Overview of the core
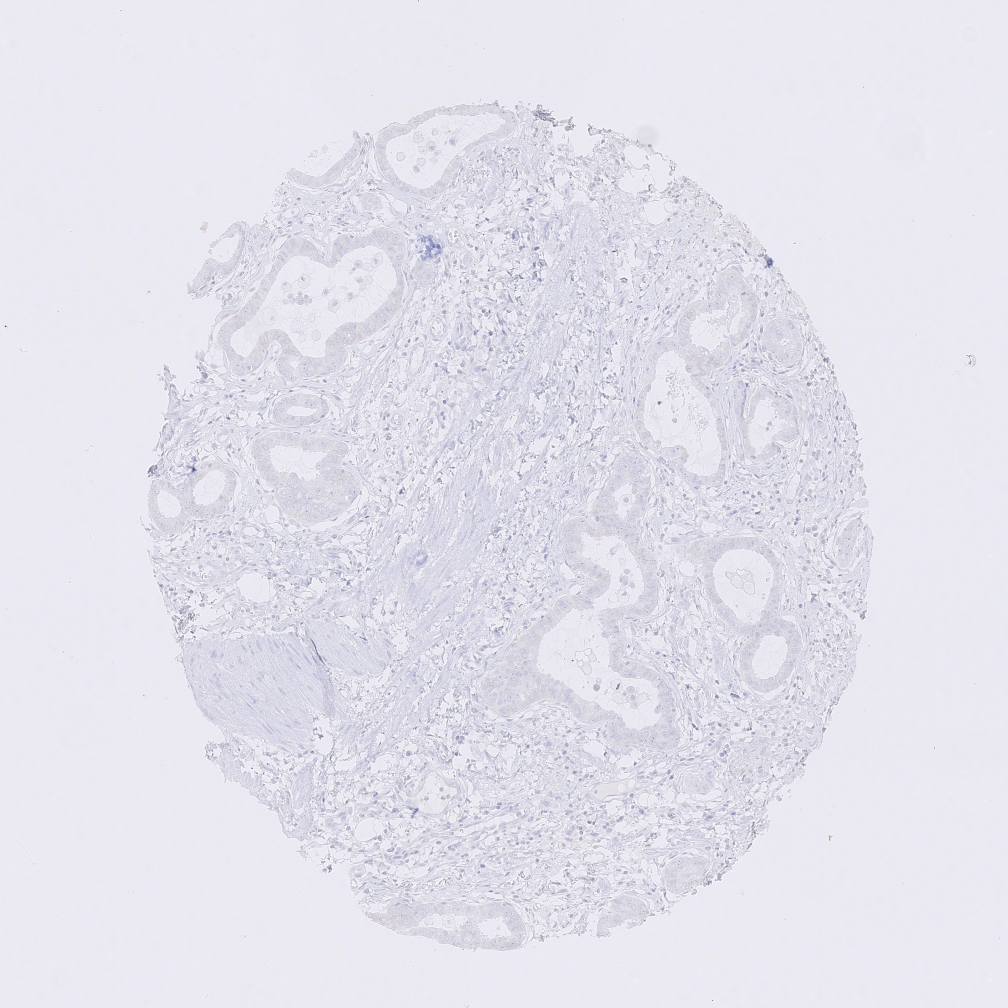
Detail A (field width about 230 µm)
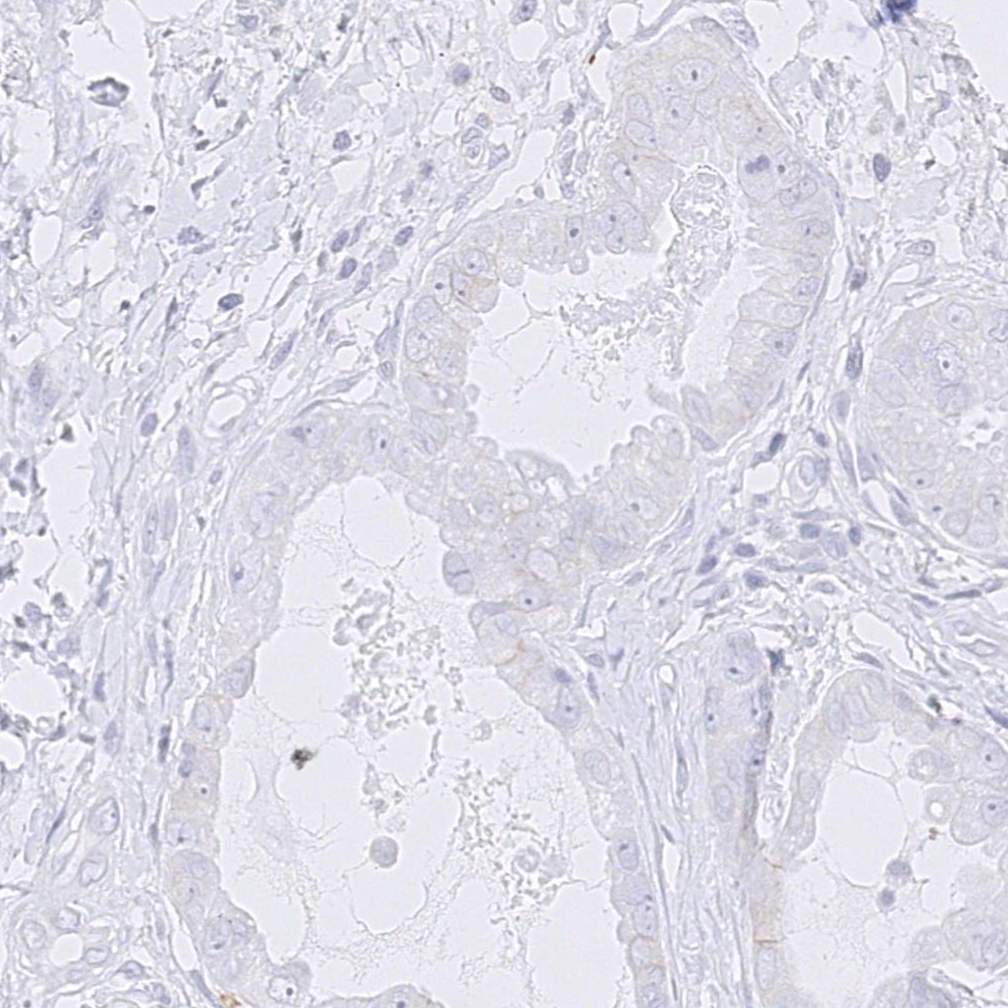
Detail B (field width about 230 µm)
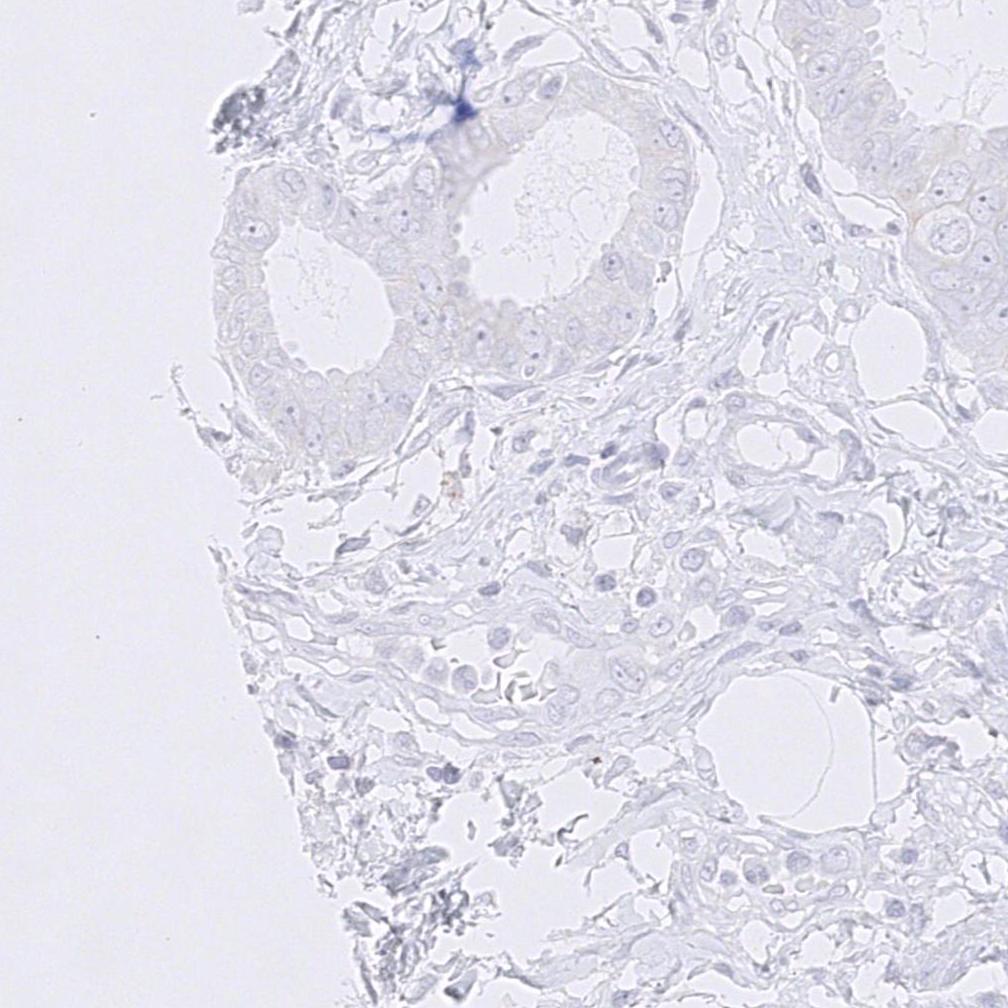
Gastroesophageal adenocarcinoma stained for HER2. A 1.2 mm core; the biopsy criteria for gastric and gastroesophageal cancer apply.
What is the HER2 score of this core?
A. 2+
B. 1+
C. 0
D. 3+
C. 0